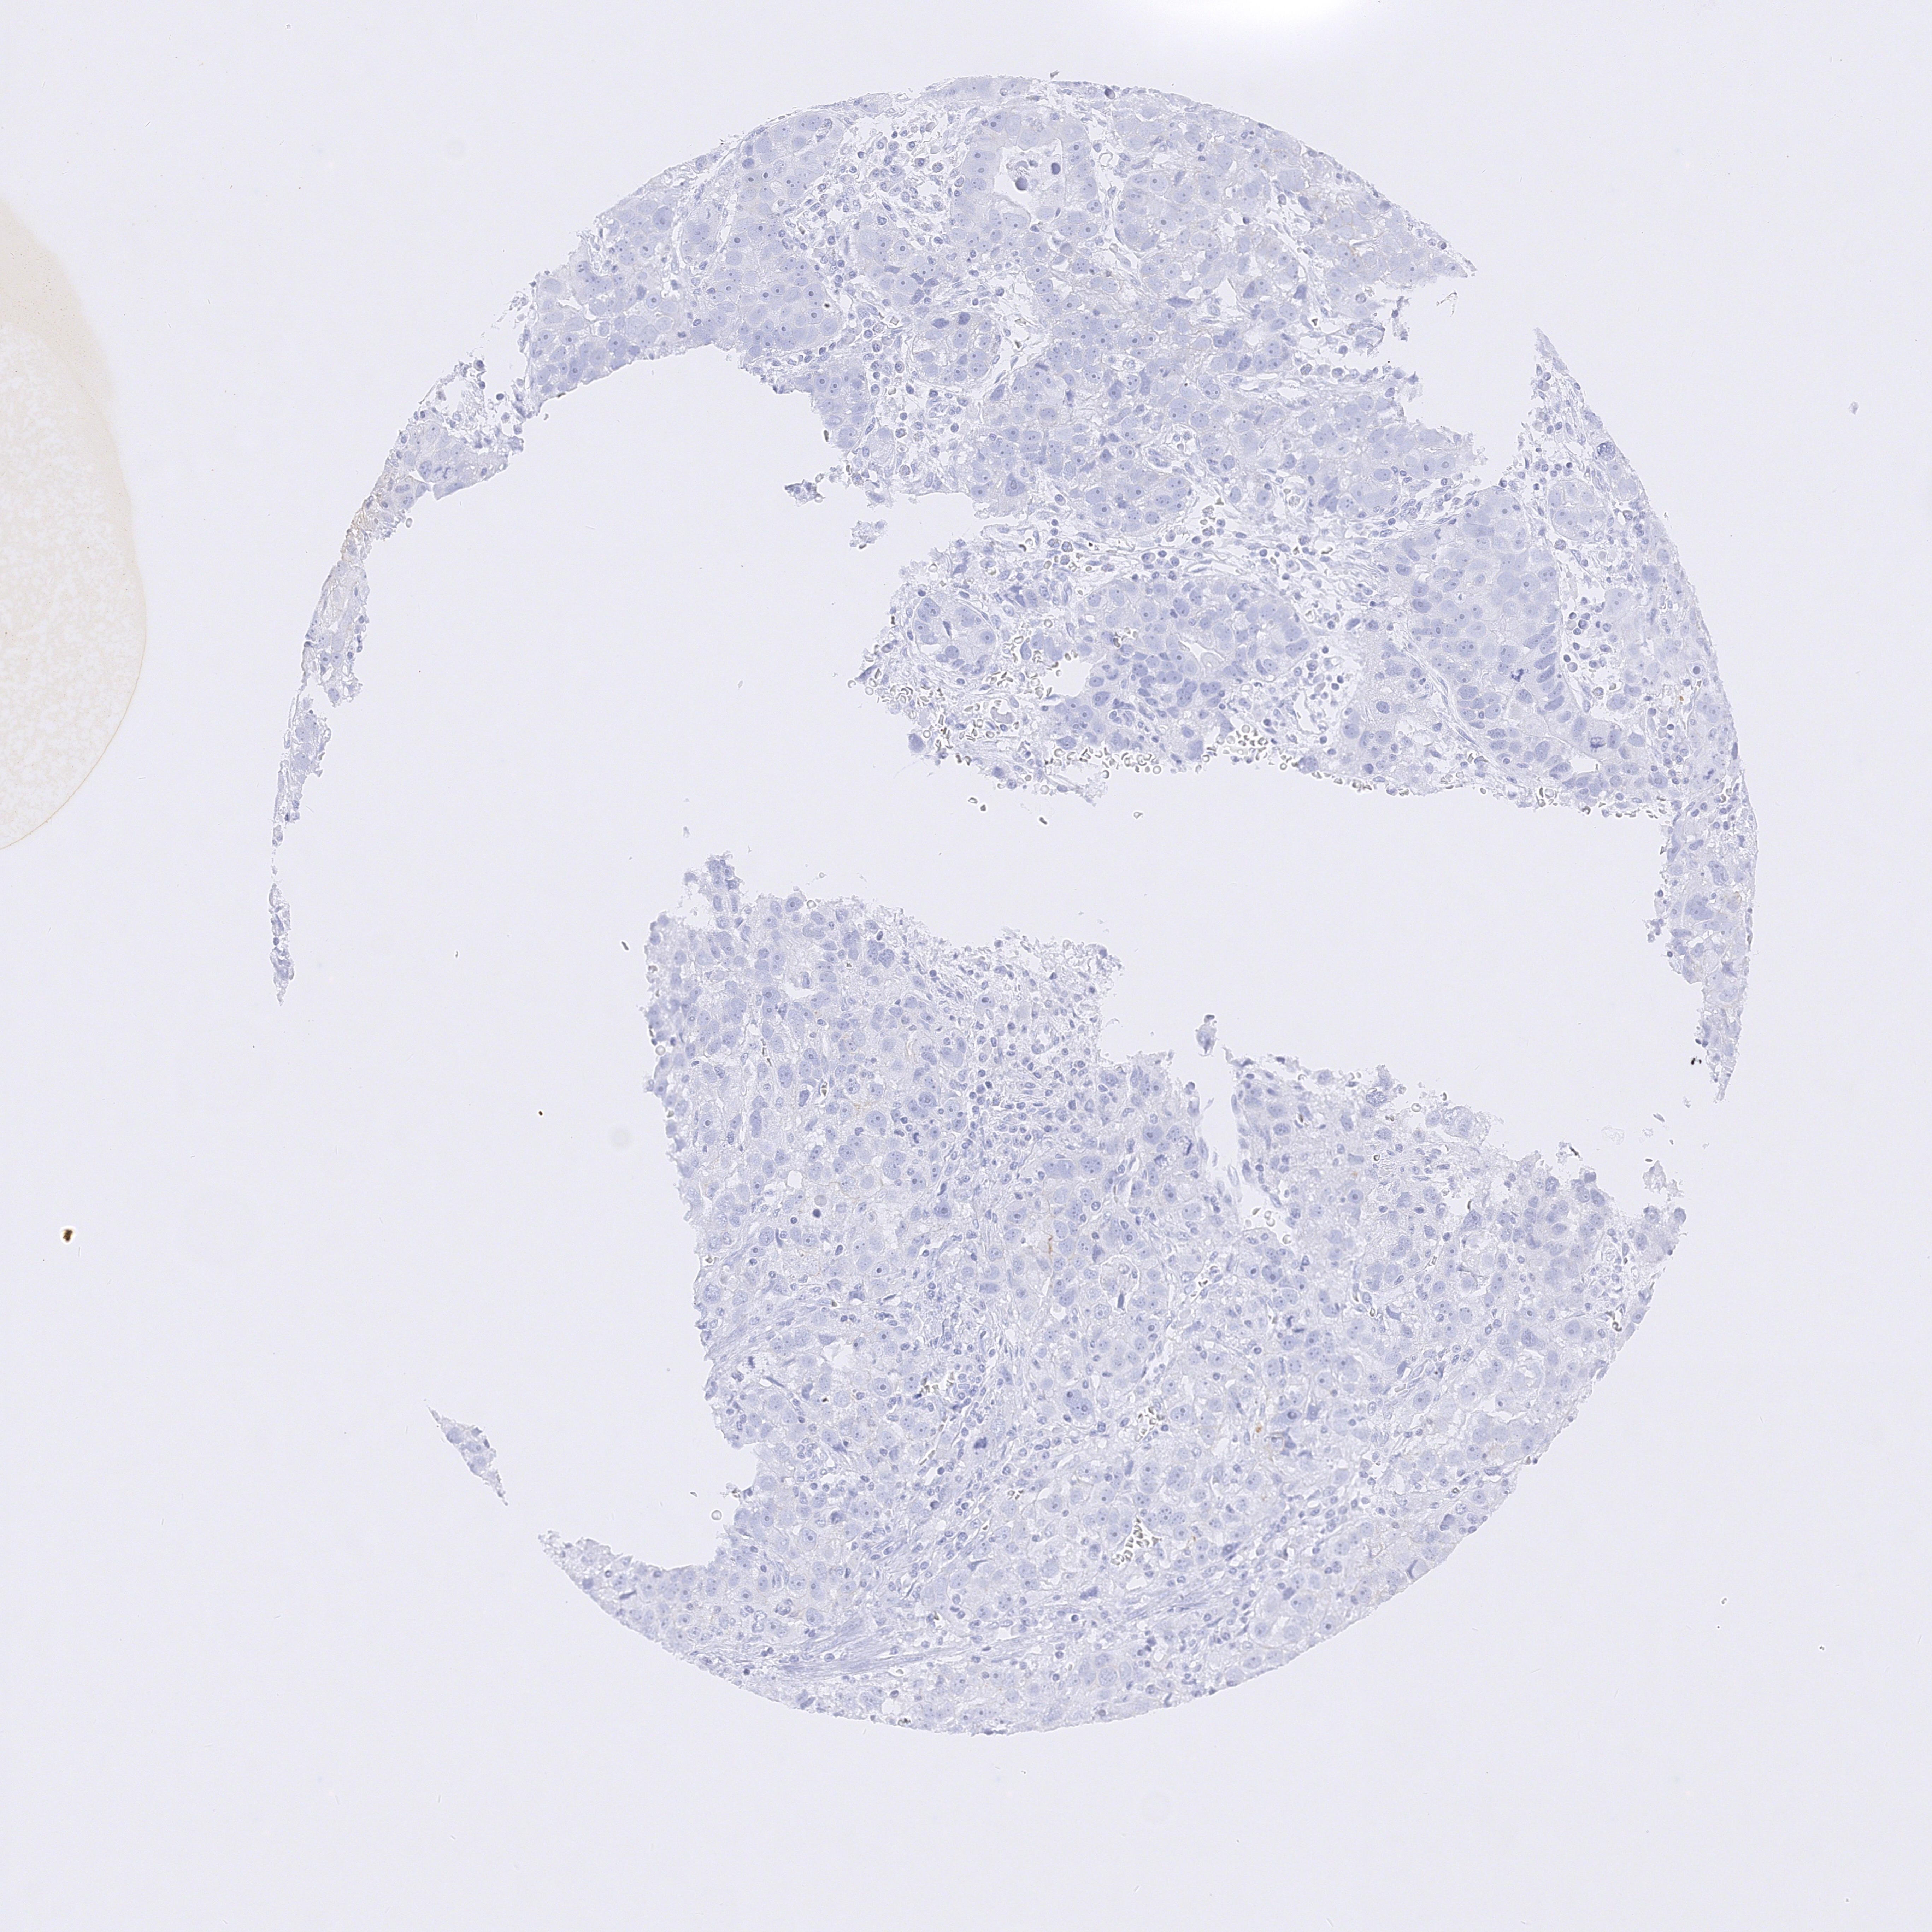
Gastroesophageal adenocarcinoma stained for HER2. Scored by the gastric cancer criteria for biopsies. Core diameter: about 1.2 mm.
HER2 score: 0
Interpretation: negative